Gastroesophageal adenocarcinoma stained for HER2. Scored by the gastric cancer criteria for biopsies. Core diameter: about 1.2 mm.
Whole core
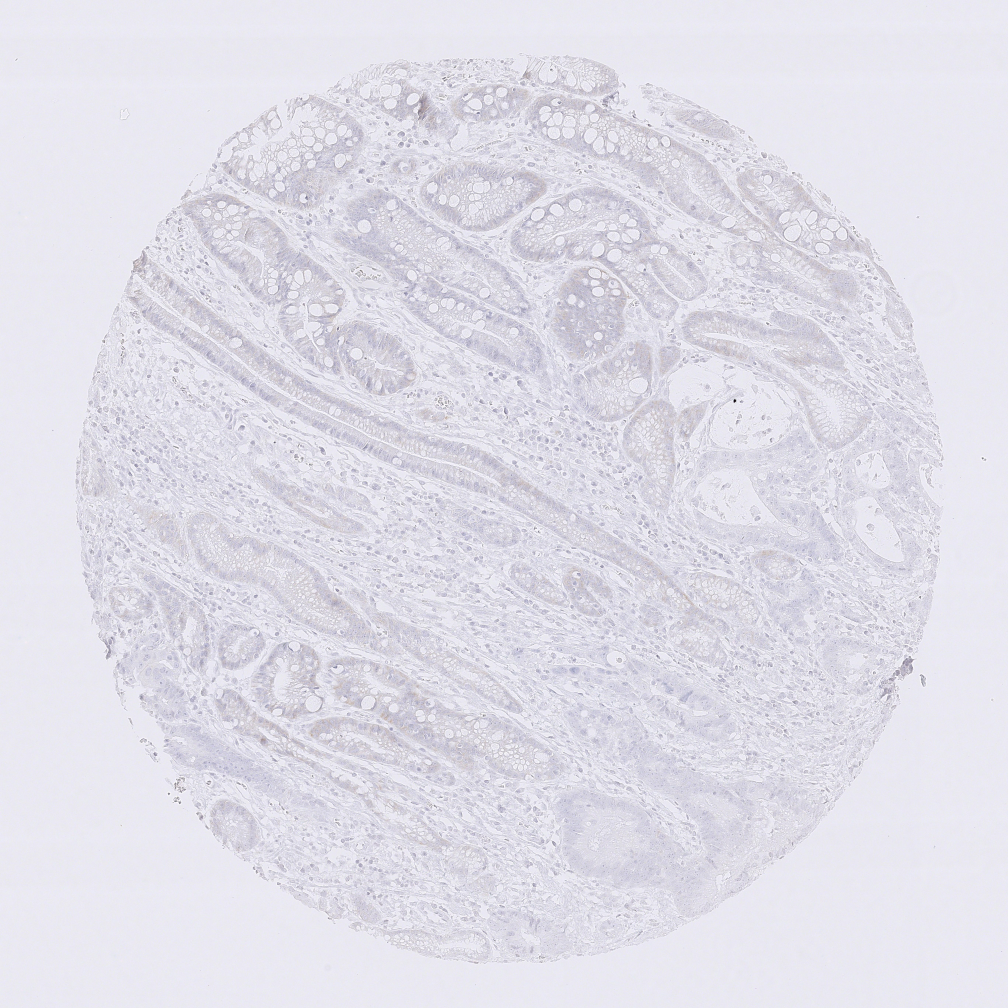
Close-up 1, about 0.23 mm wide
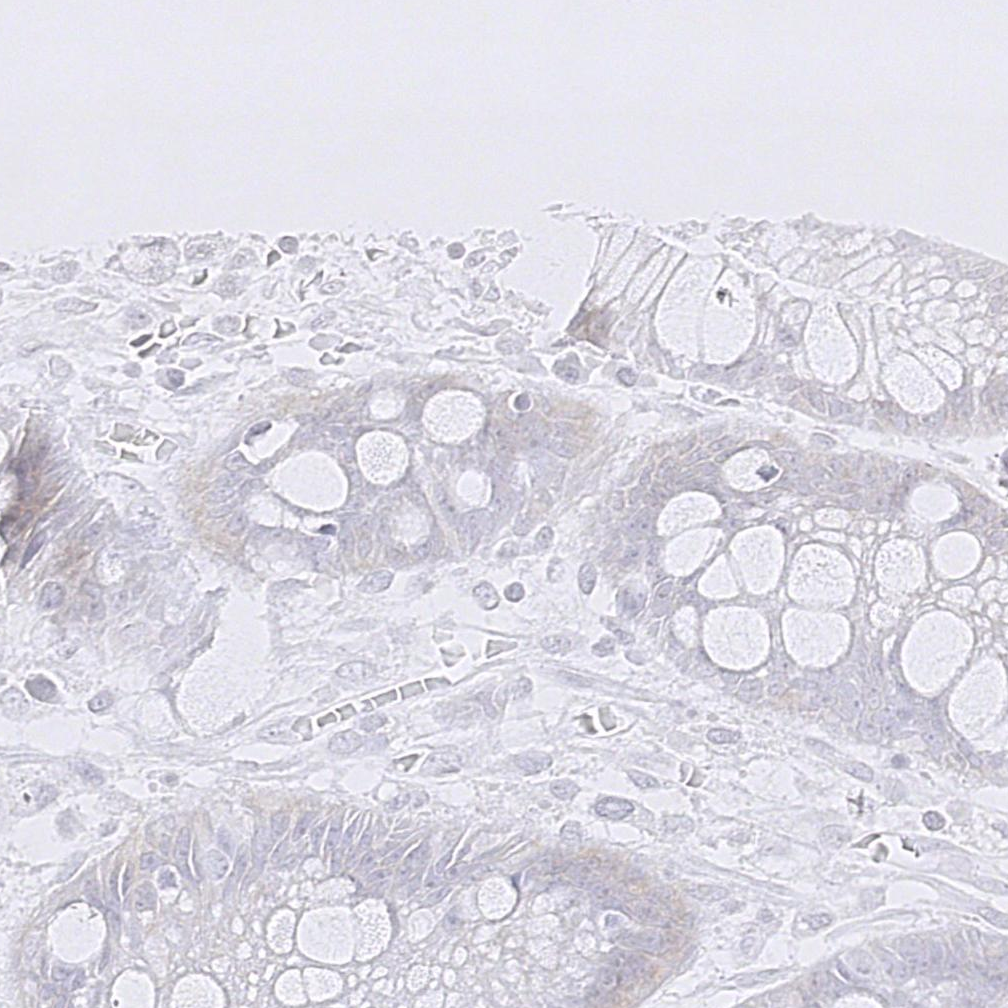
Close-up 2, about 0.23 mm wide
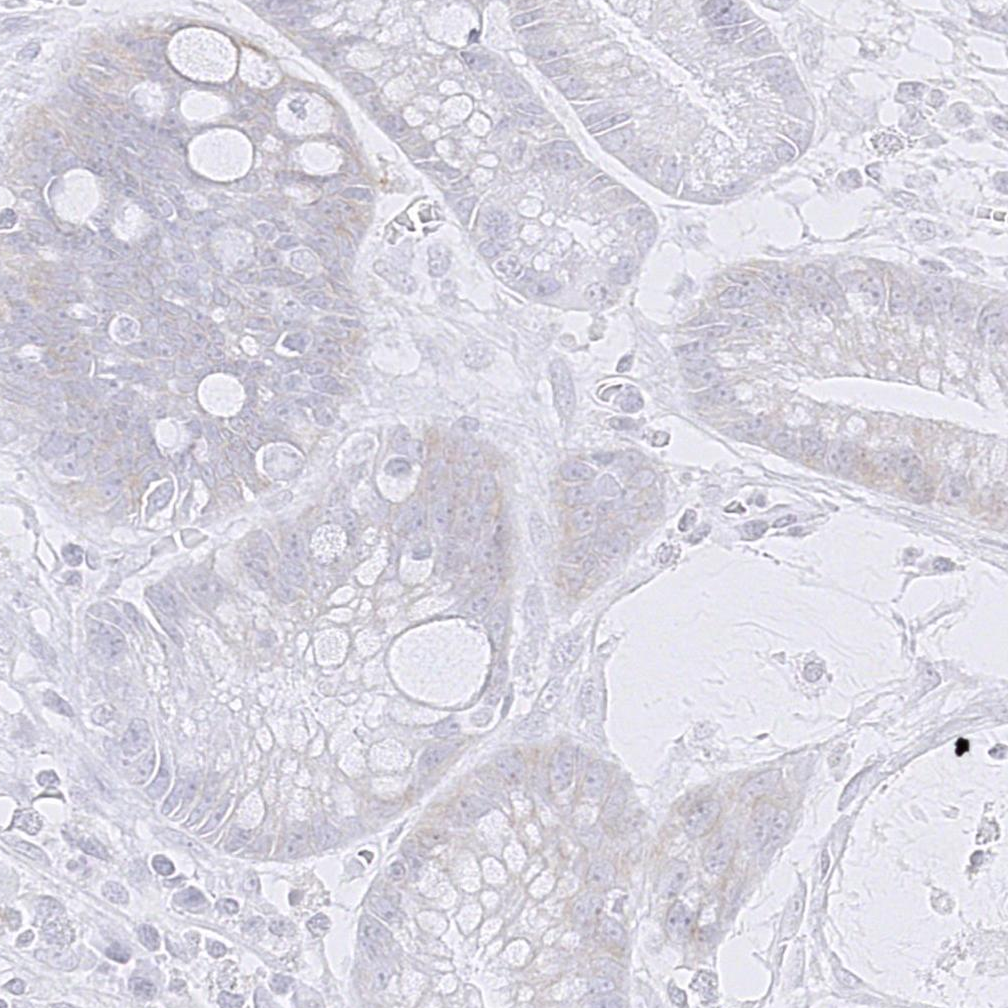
HER2 score 0, defined as no membrane staining, or staining in fewer than 5 tumor cells. The result is negative.